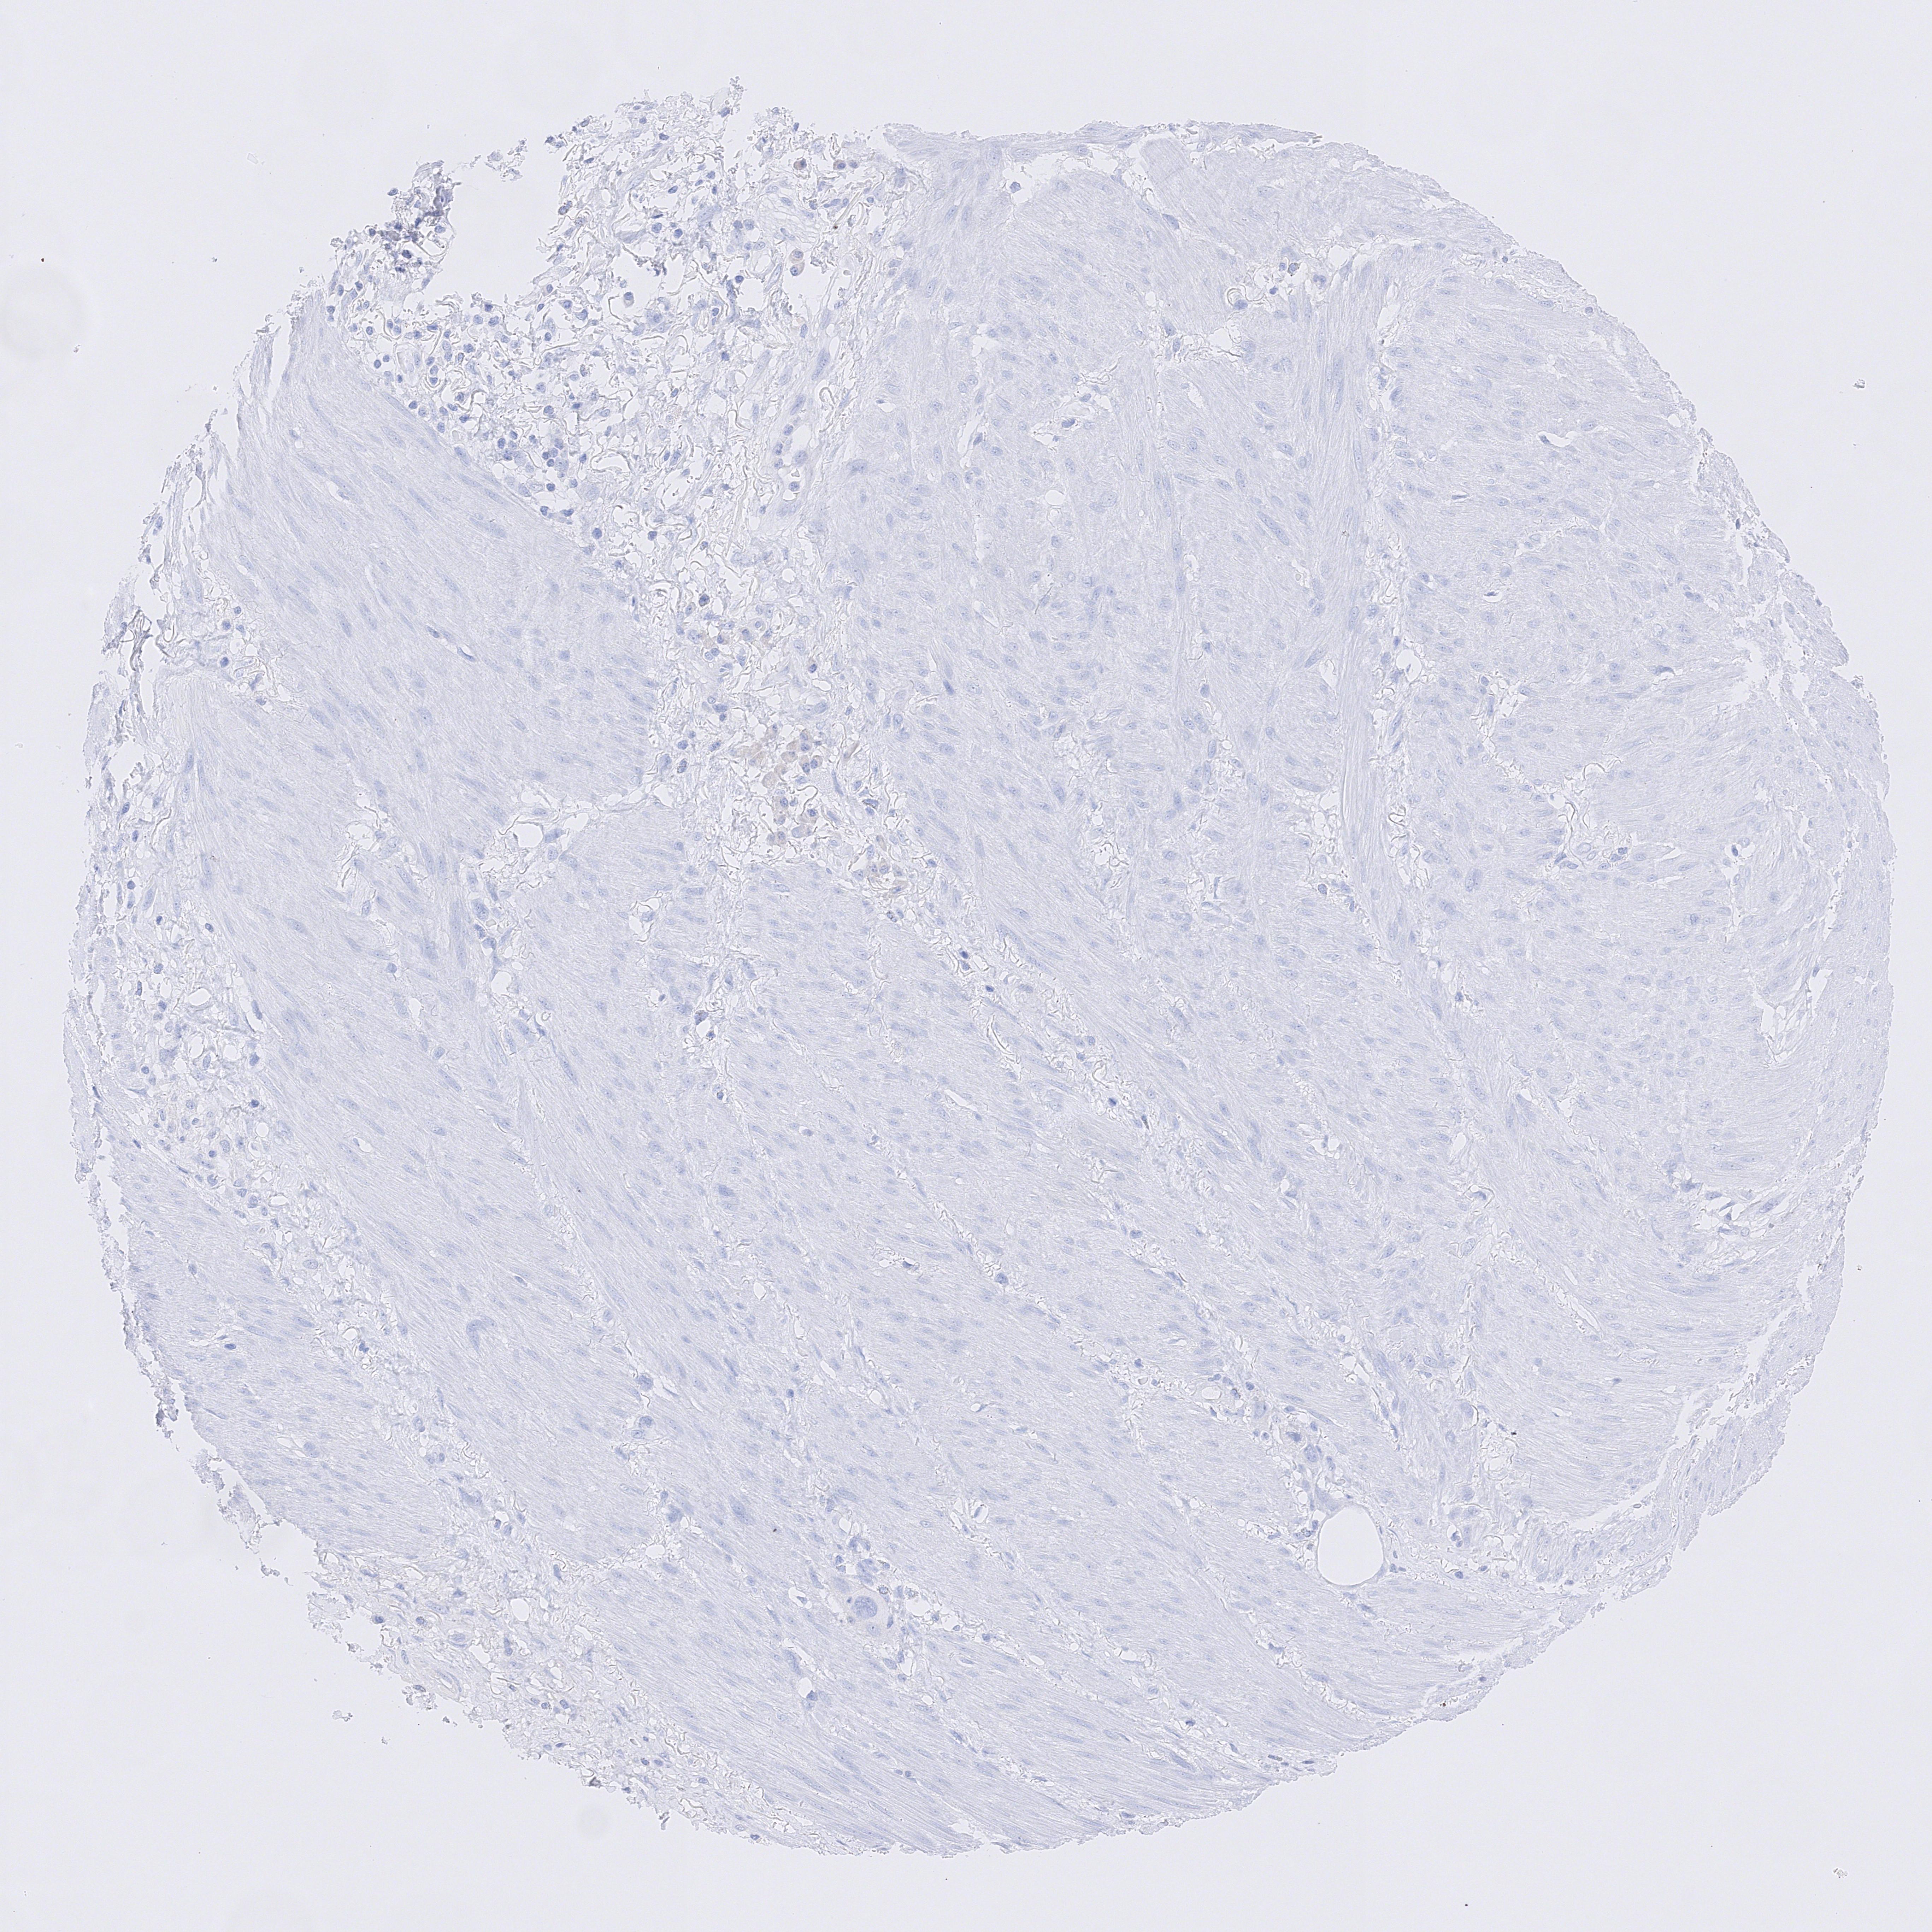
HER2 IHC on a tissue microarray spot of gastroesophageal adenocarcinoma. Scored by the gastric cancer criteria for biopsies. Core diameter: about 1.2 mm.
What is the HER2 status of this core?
The core is HER2-negative.